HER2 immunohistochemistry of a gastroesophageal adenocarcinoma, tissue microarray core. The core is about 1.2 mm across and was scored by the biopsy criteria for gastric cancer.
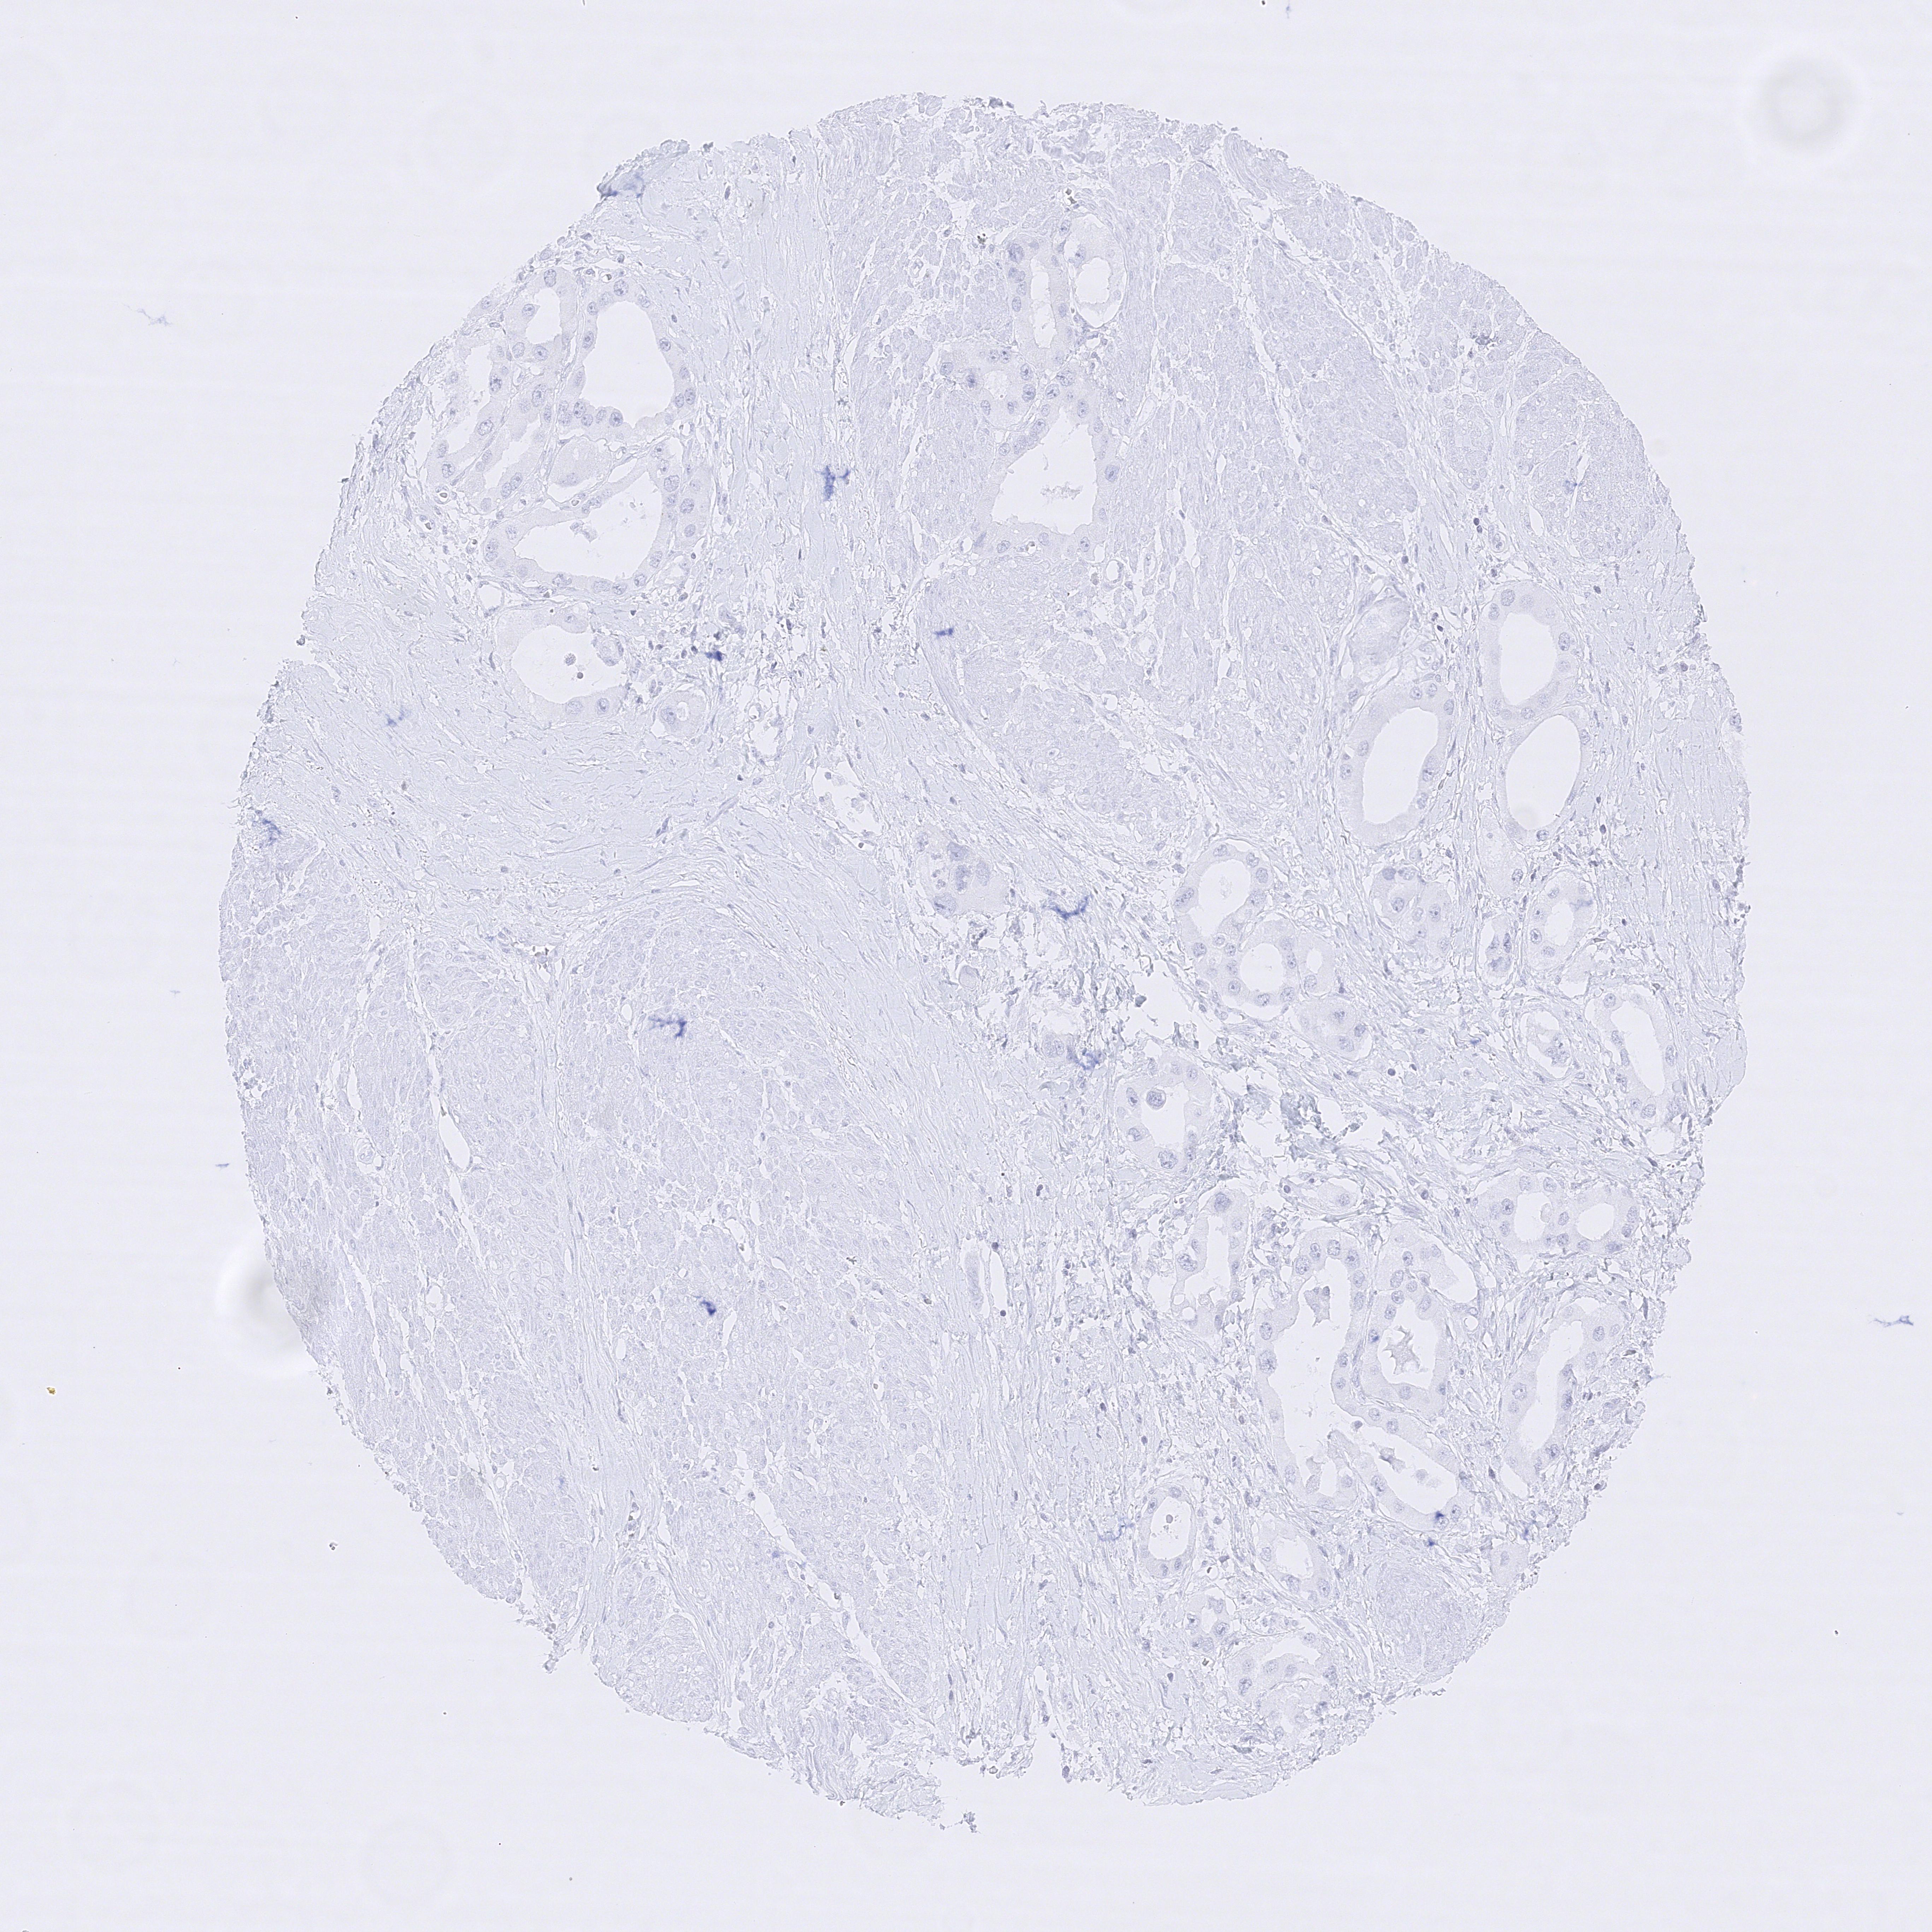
{"her2_ihc_score": "0", "interpretation": "negative"}